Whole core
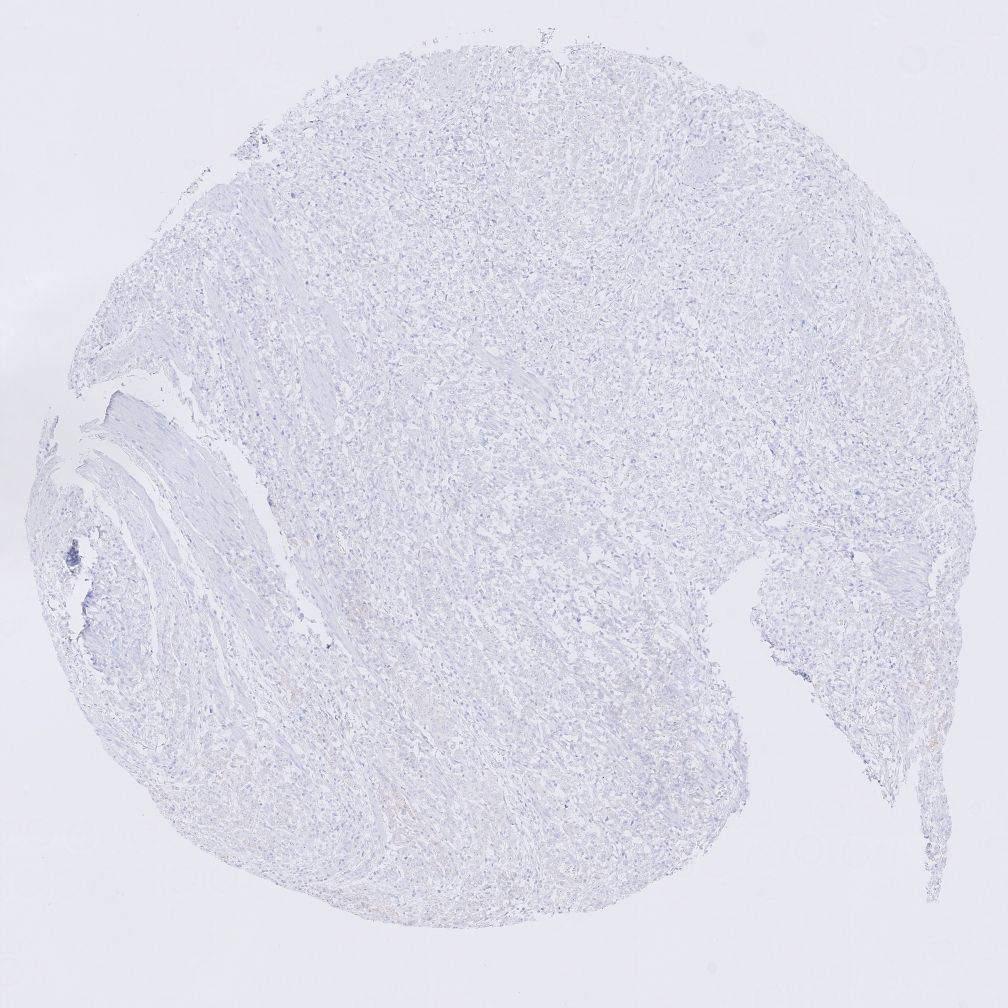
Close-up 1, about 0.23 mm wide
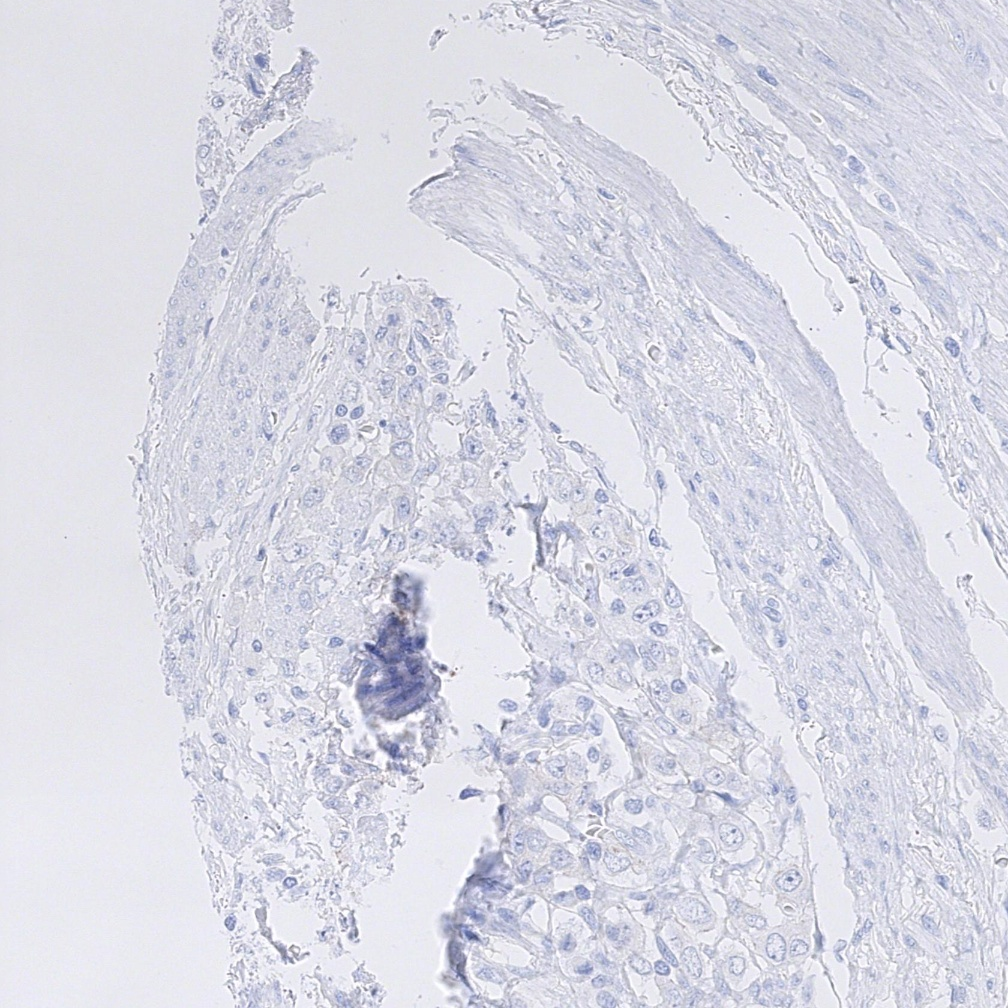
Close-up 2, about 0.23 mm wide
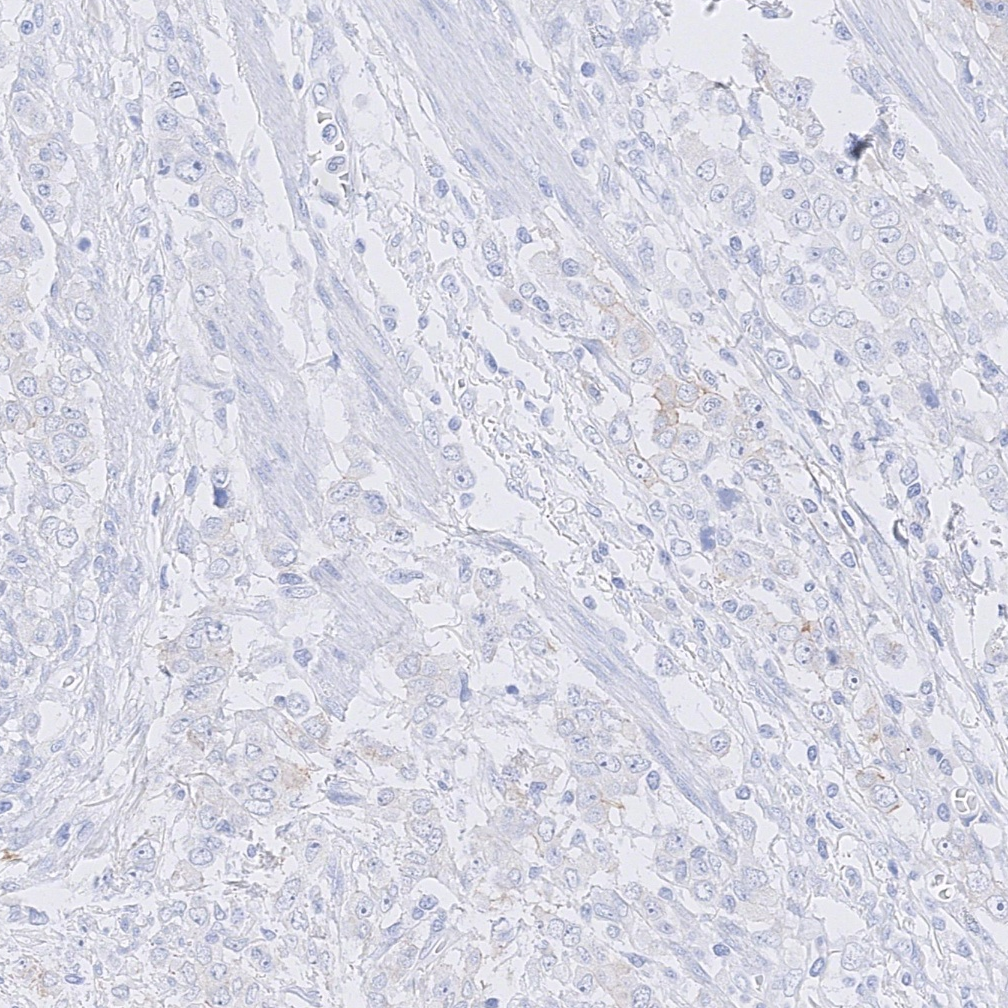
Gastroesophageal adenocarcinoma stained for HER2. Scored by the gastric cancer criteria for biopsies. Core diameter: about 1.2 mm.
HER2 status: negative.